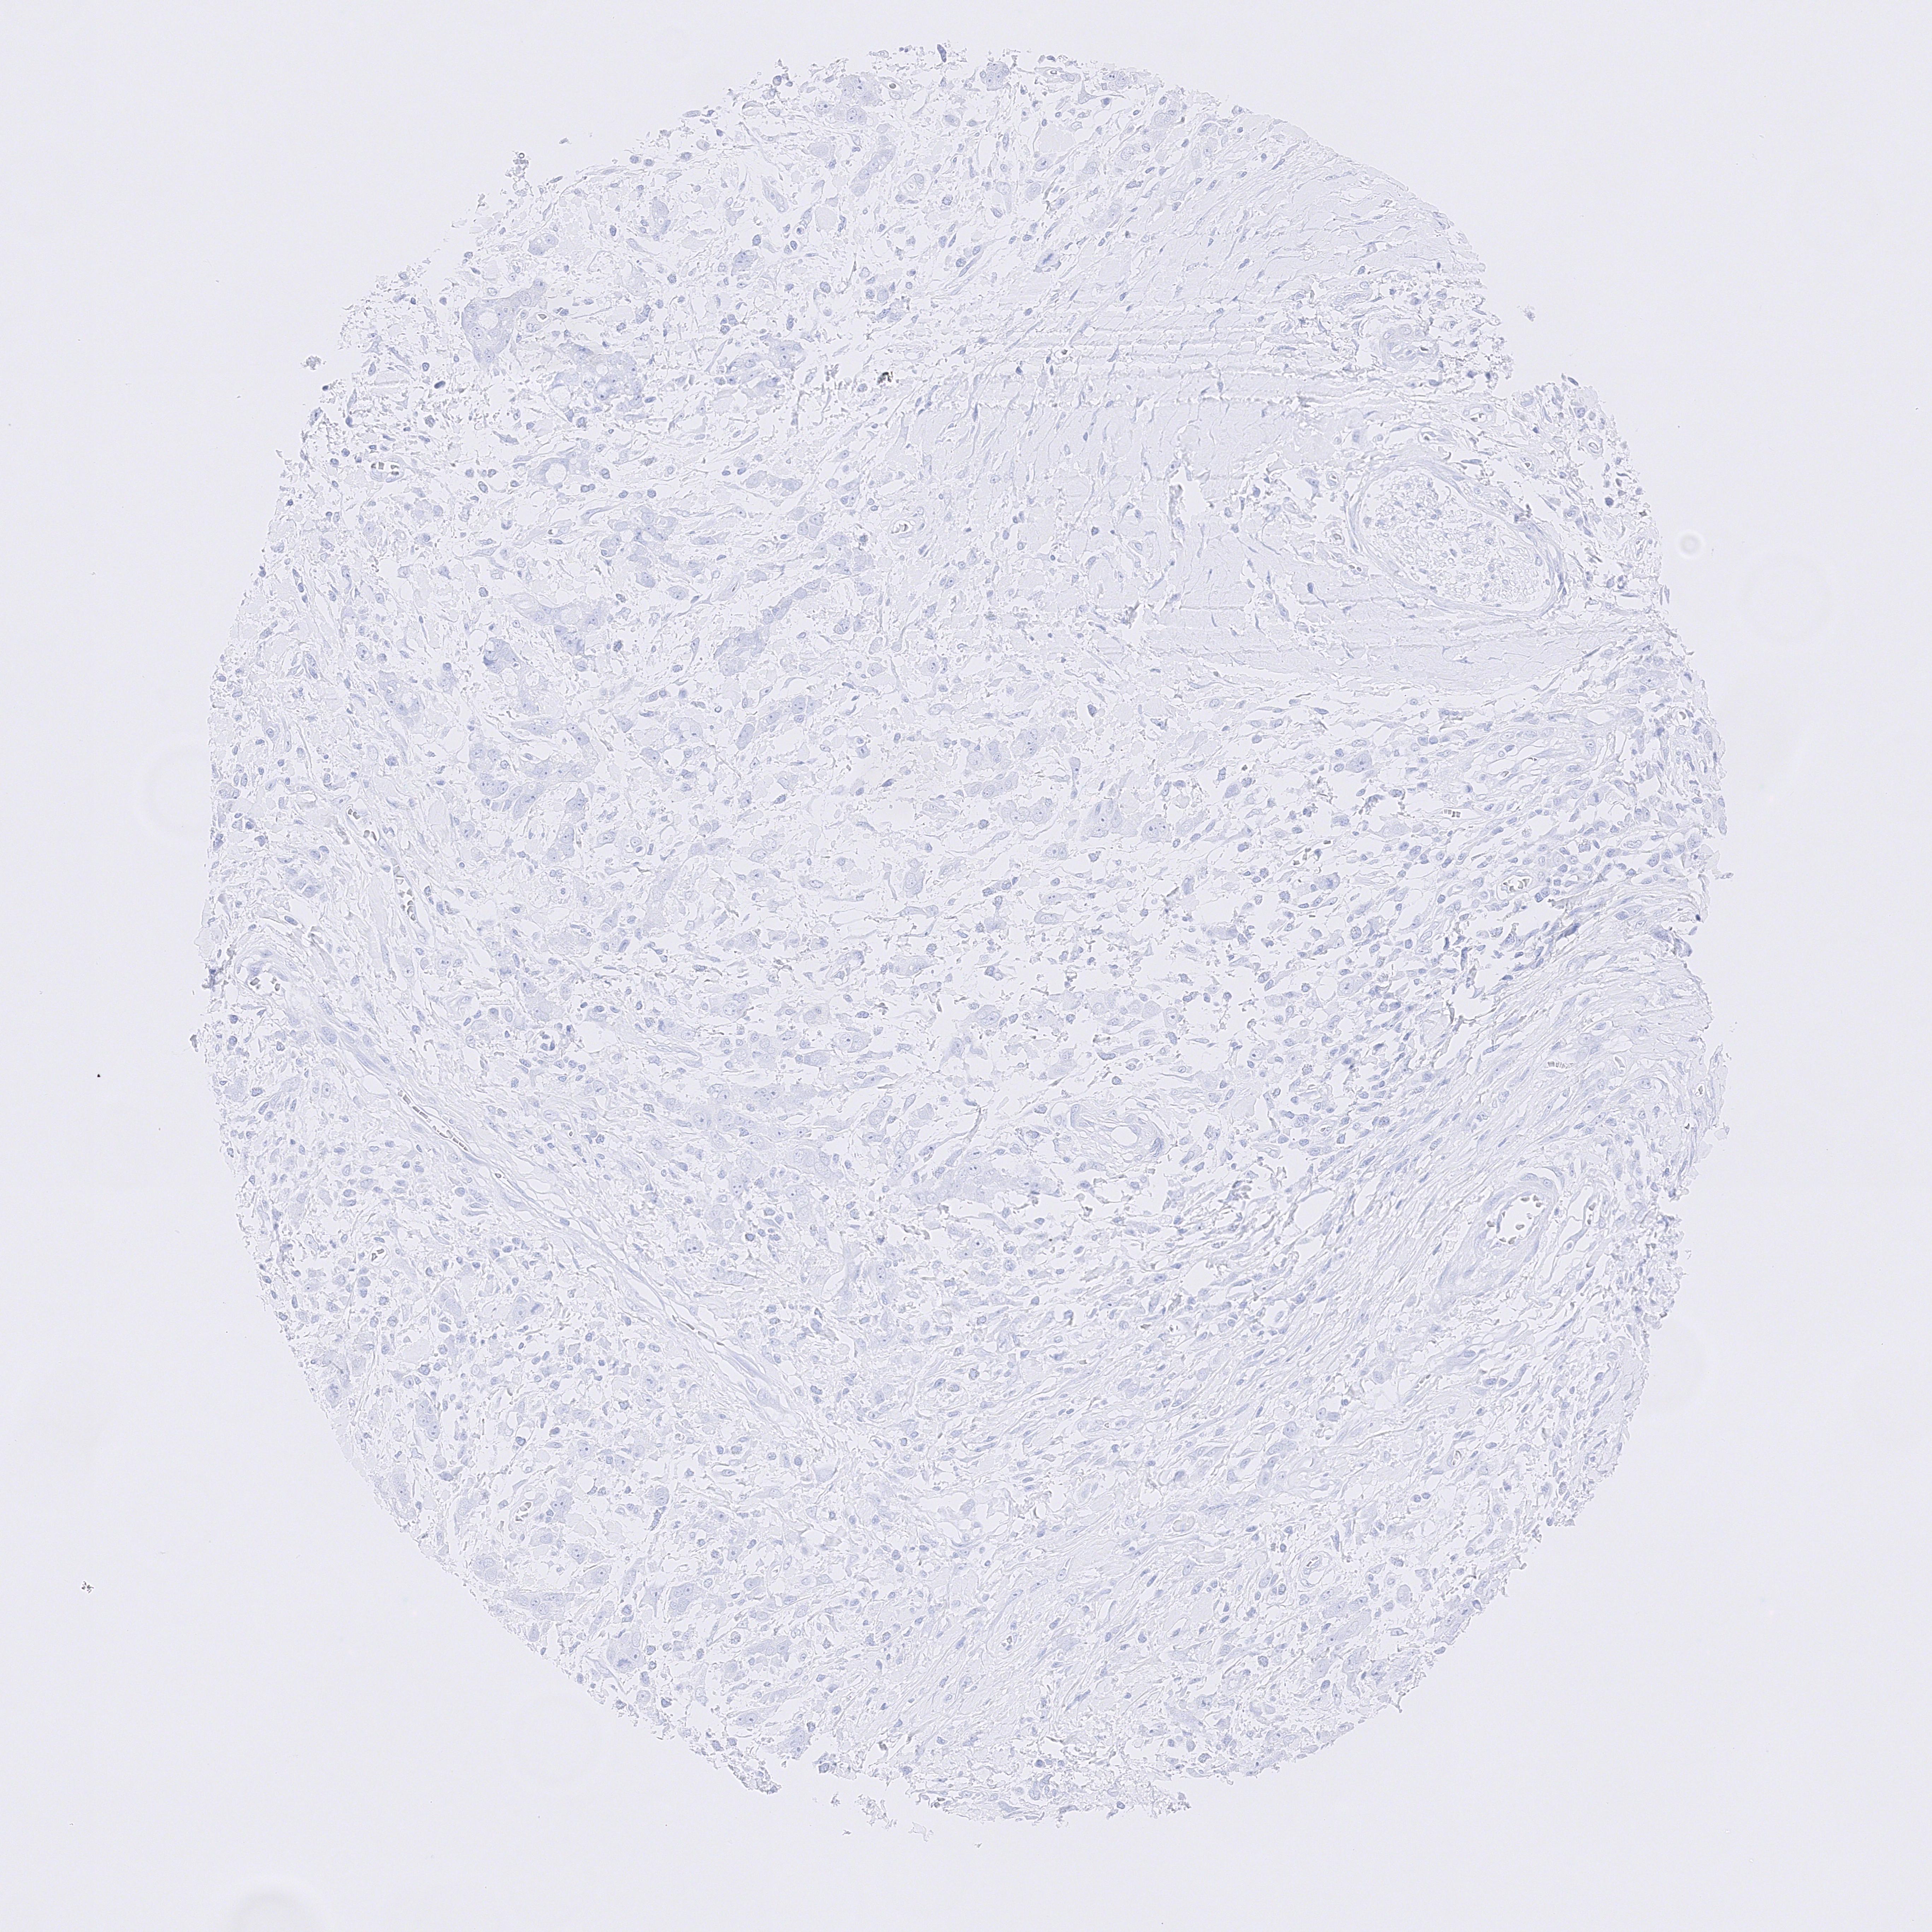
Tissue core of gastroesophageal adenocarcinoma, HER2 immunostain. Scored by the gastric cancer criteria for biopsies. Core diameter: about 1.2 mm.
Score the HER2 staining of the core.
IHC score 0, defined as no group of 5 or more tumor cells with membrane staining. The result is negative.